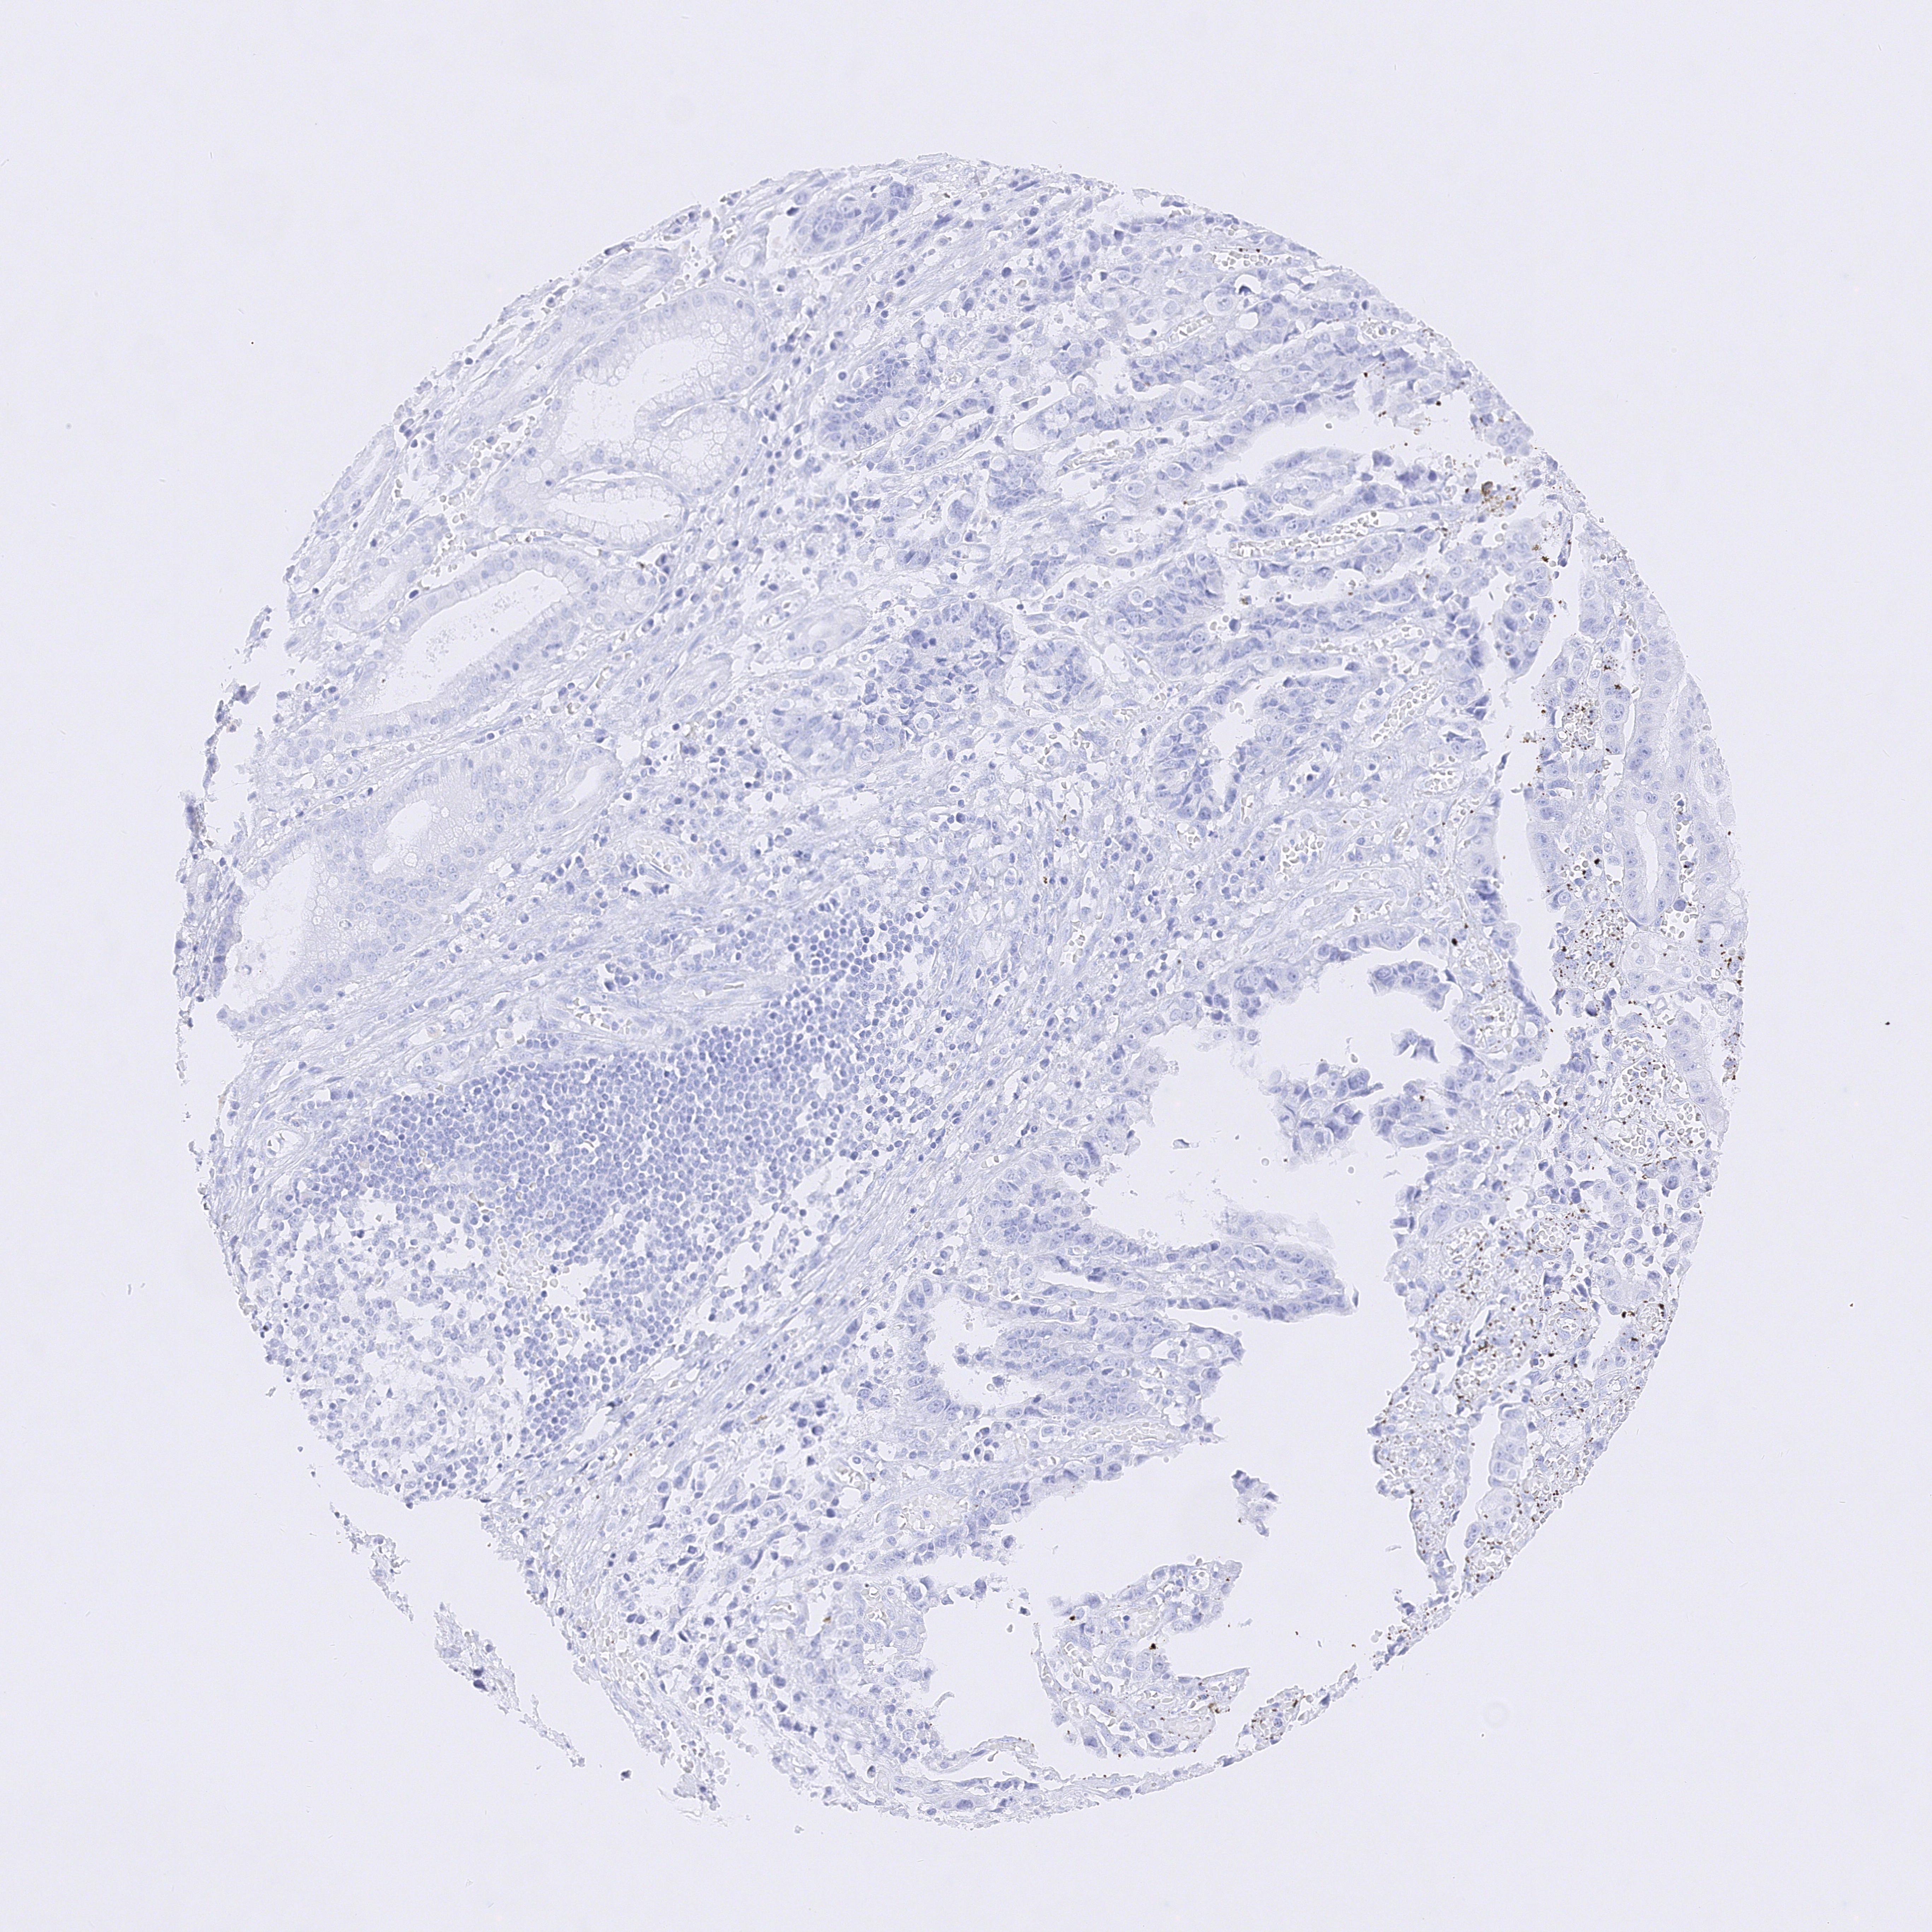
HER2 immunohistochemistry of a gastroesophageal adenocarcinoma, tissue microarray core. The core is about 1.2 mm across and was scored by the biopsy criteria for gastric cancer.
HER2 score: 0 (negative).